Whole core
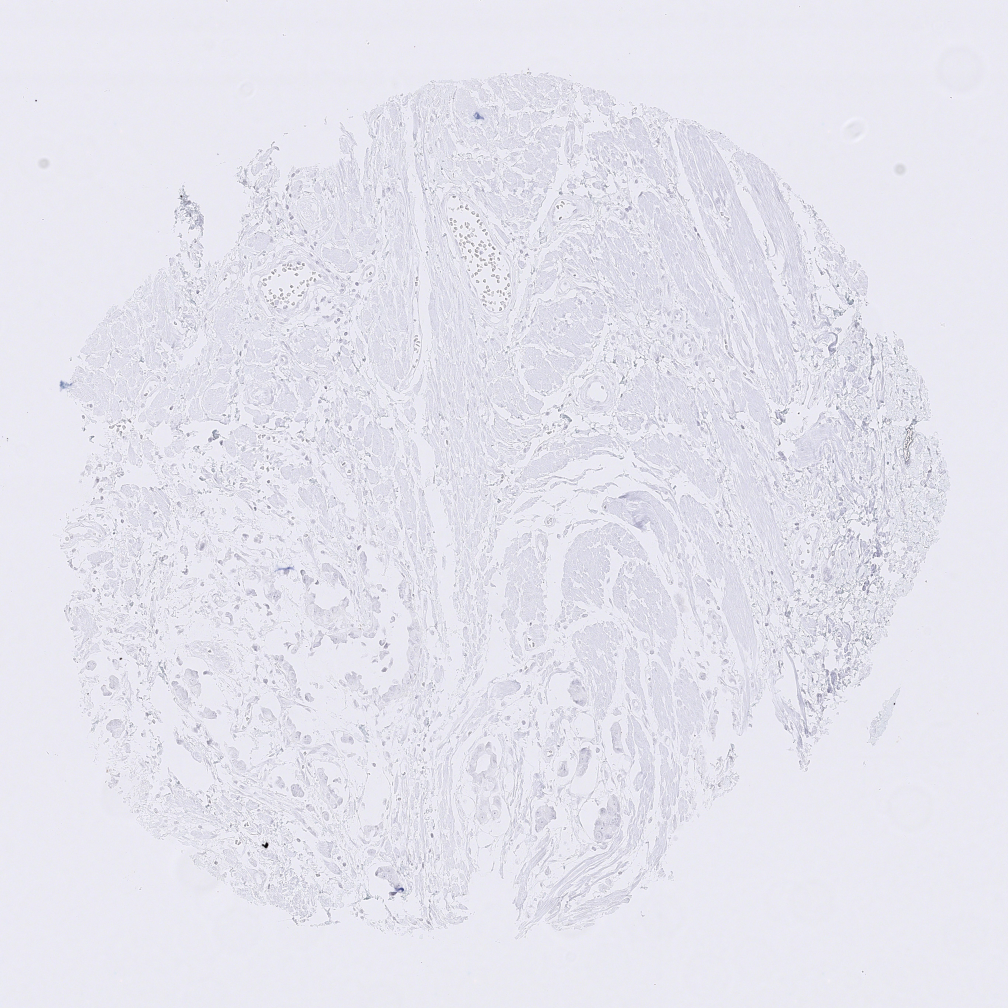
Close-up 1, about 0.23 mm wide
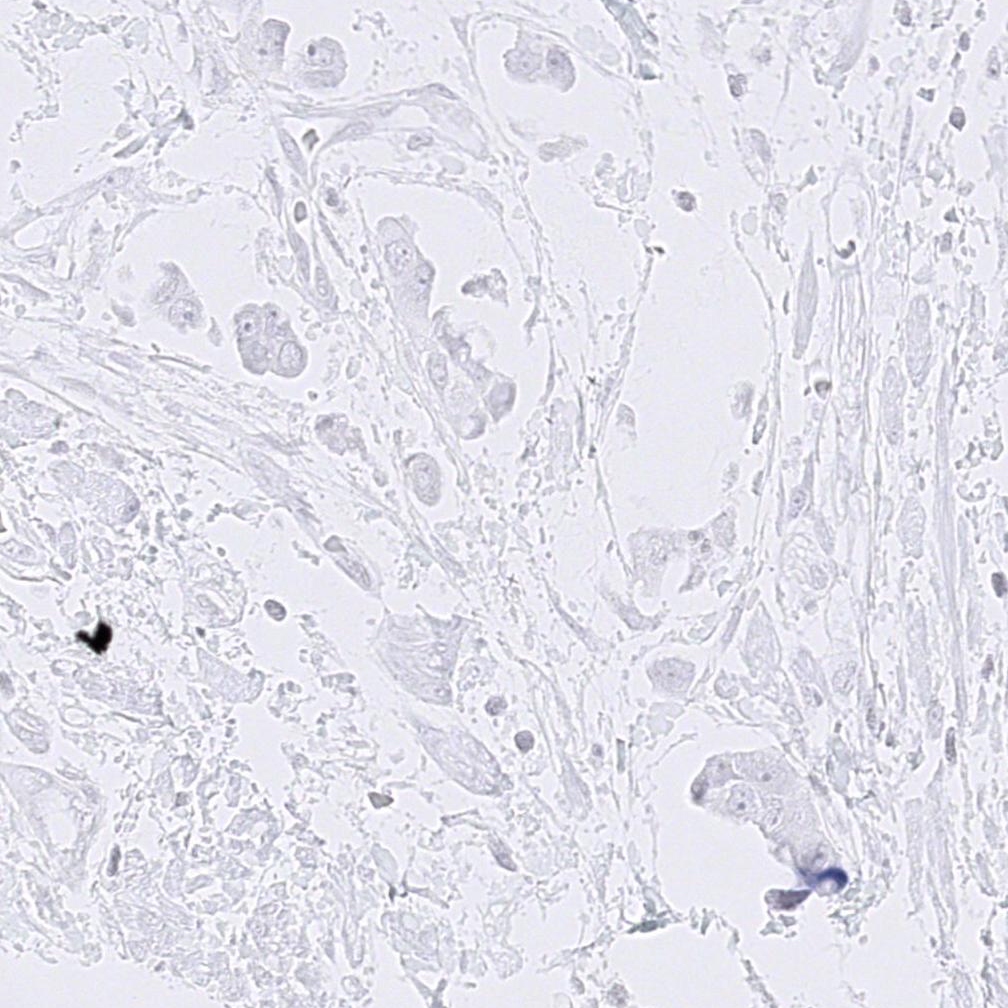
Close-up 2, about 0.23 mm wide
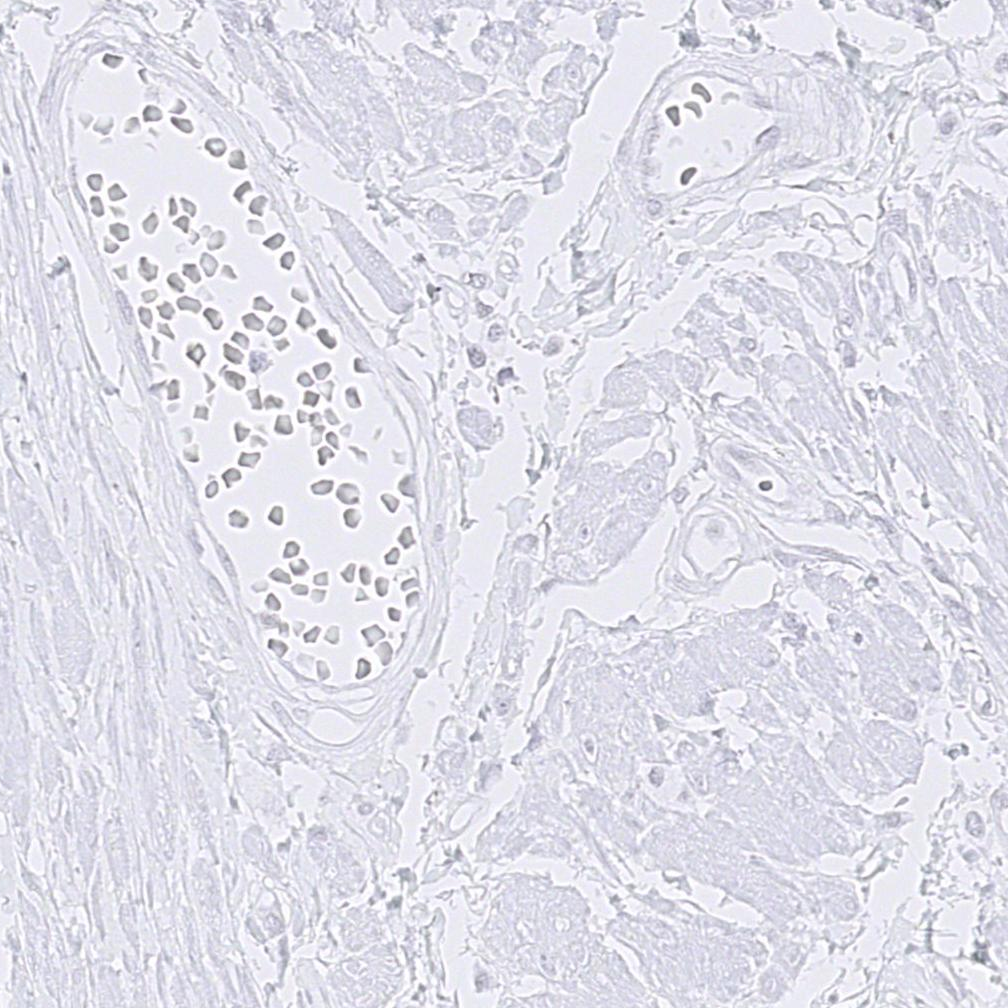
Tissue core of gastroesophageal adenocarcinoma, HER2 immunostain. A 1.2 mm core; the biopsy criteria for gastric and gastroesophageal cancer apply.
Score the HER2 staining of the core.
HER2 score: 0, negative. This score means no membrane staining, or staining in fewer than 5 tumor cells.